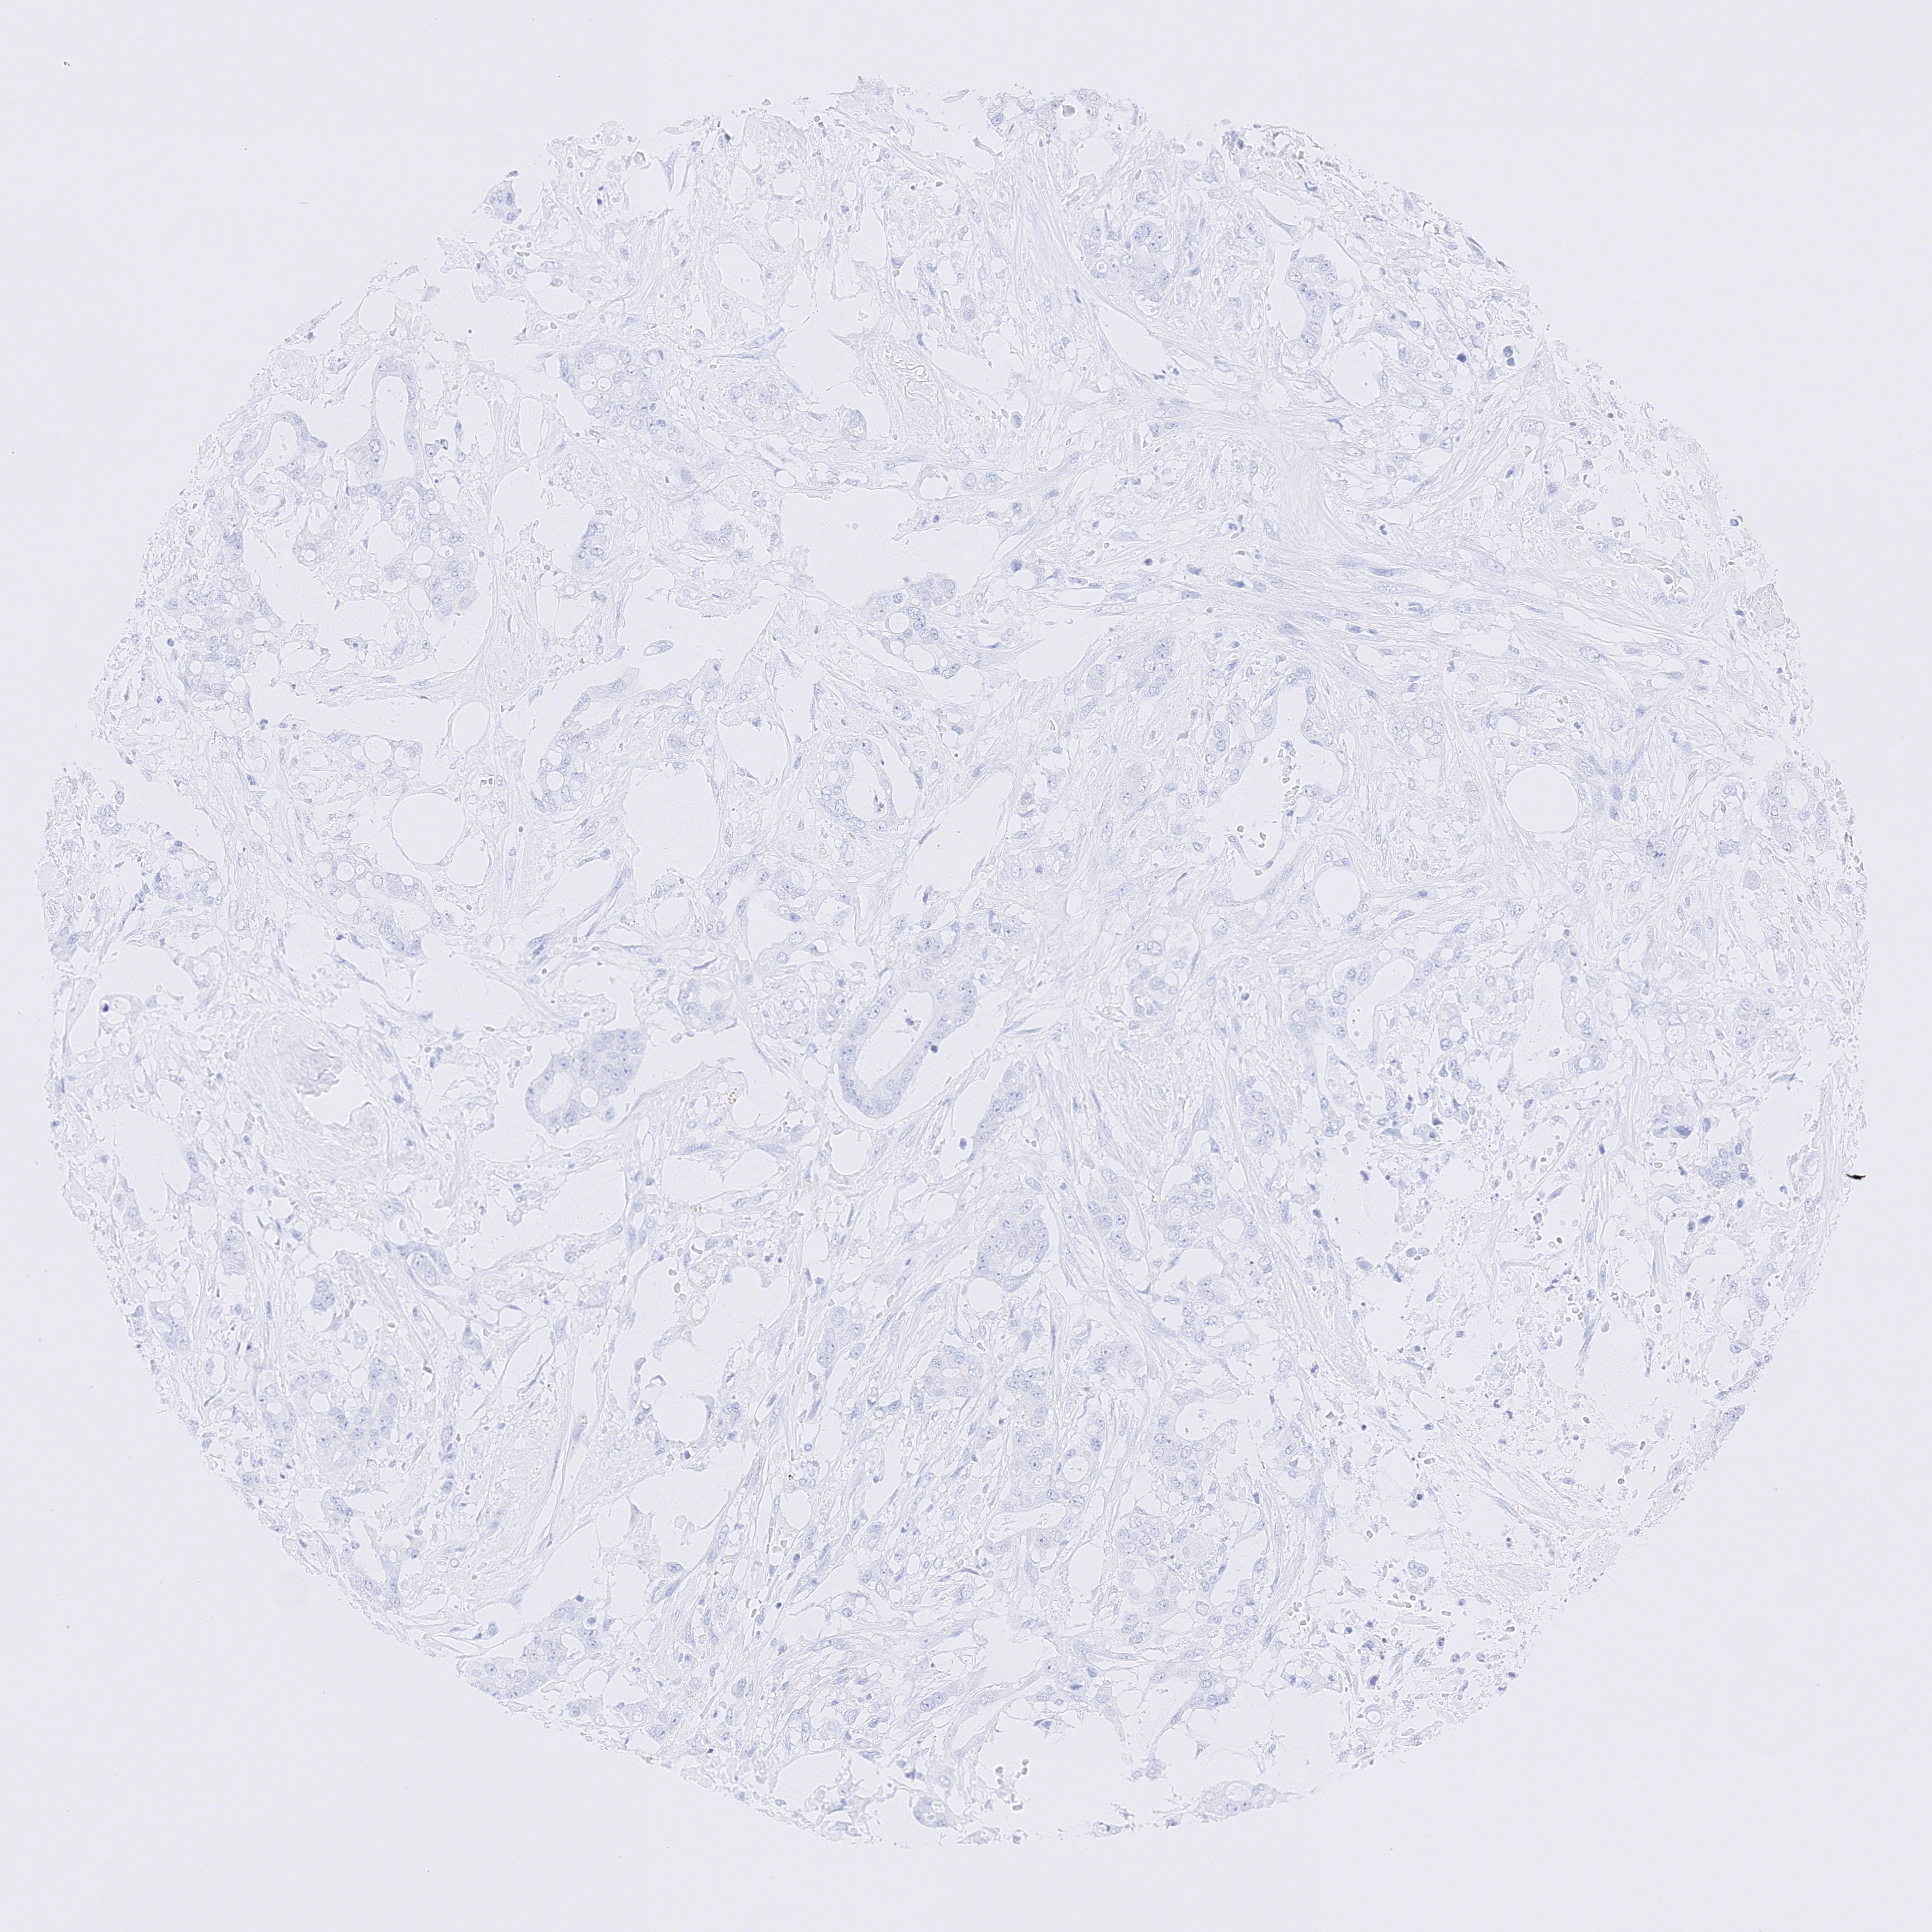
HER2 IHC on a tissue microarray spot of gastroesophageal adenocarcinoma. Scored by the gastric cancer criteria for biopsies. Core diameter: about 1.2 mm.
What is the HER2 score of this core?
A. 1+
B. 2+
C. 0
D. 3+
C. 0